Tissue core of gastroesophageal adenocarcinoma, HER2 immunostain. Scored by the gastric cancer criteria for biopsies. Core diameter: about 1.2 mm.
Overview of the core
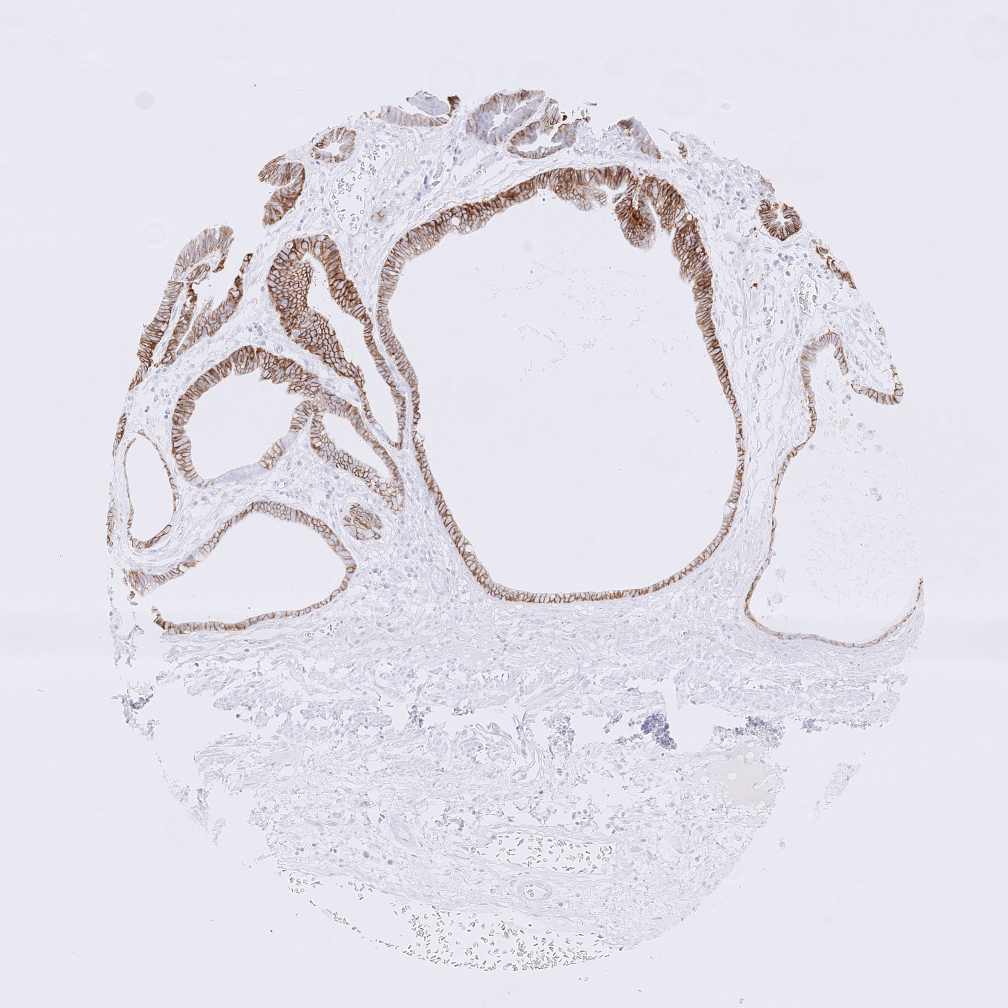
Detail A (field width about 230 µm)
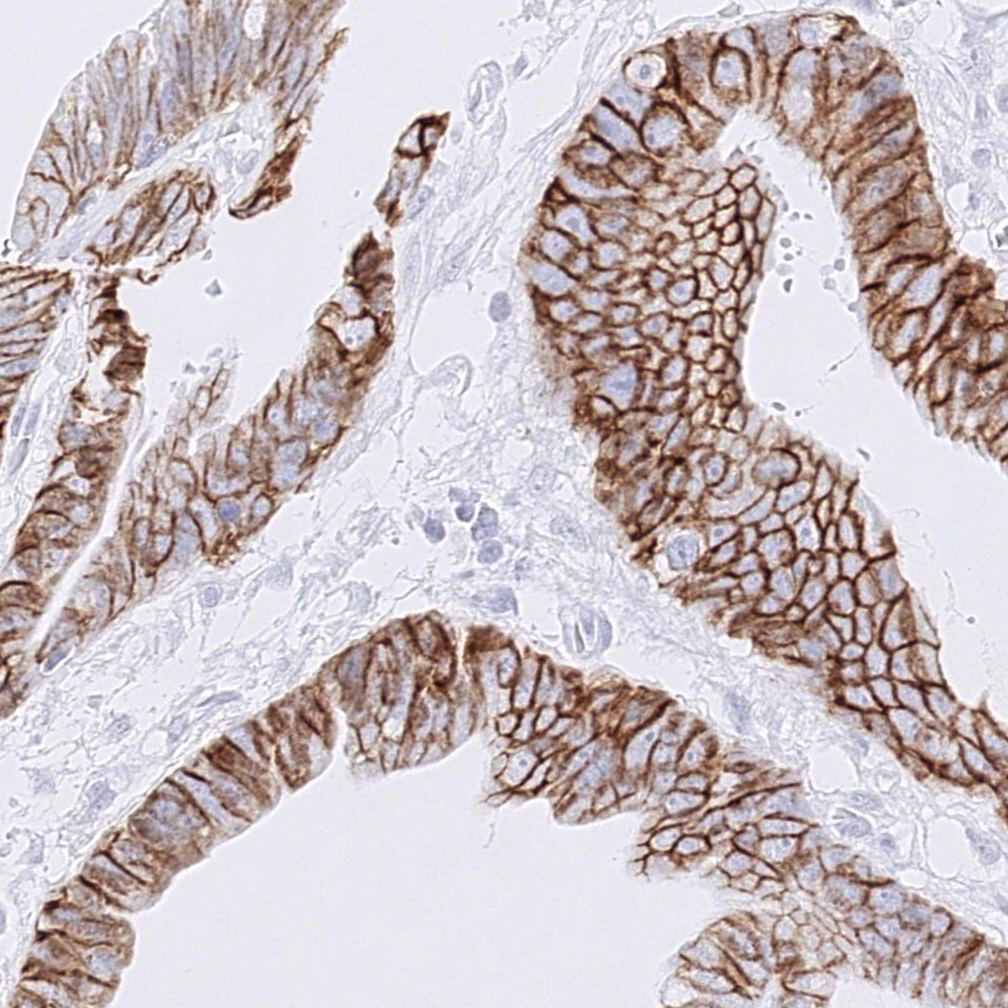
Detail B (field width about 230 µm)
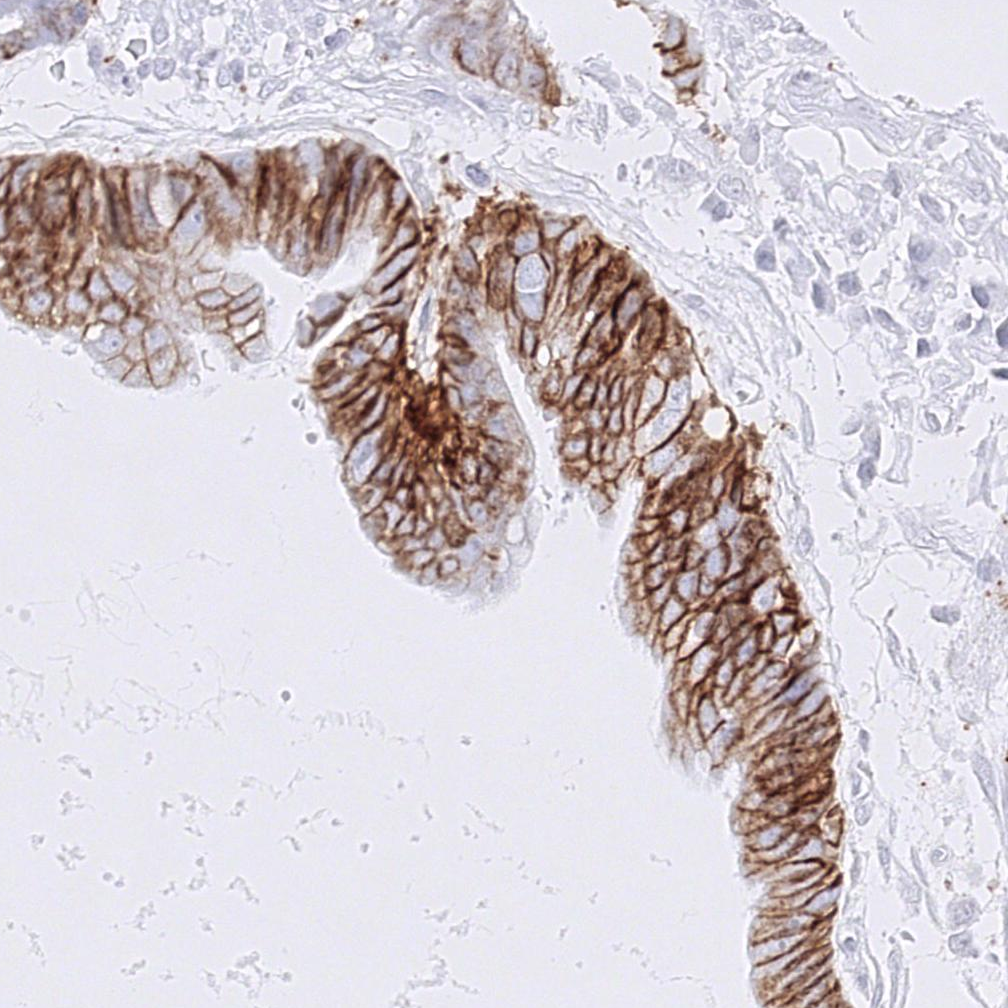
IHC score: 3+
Interpretation: positive